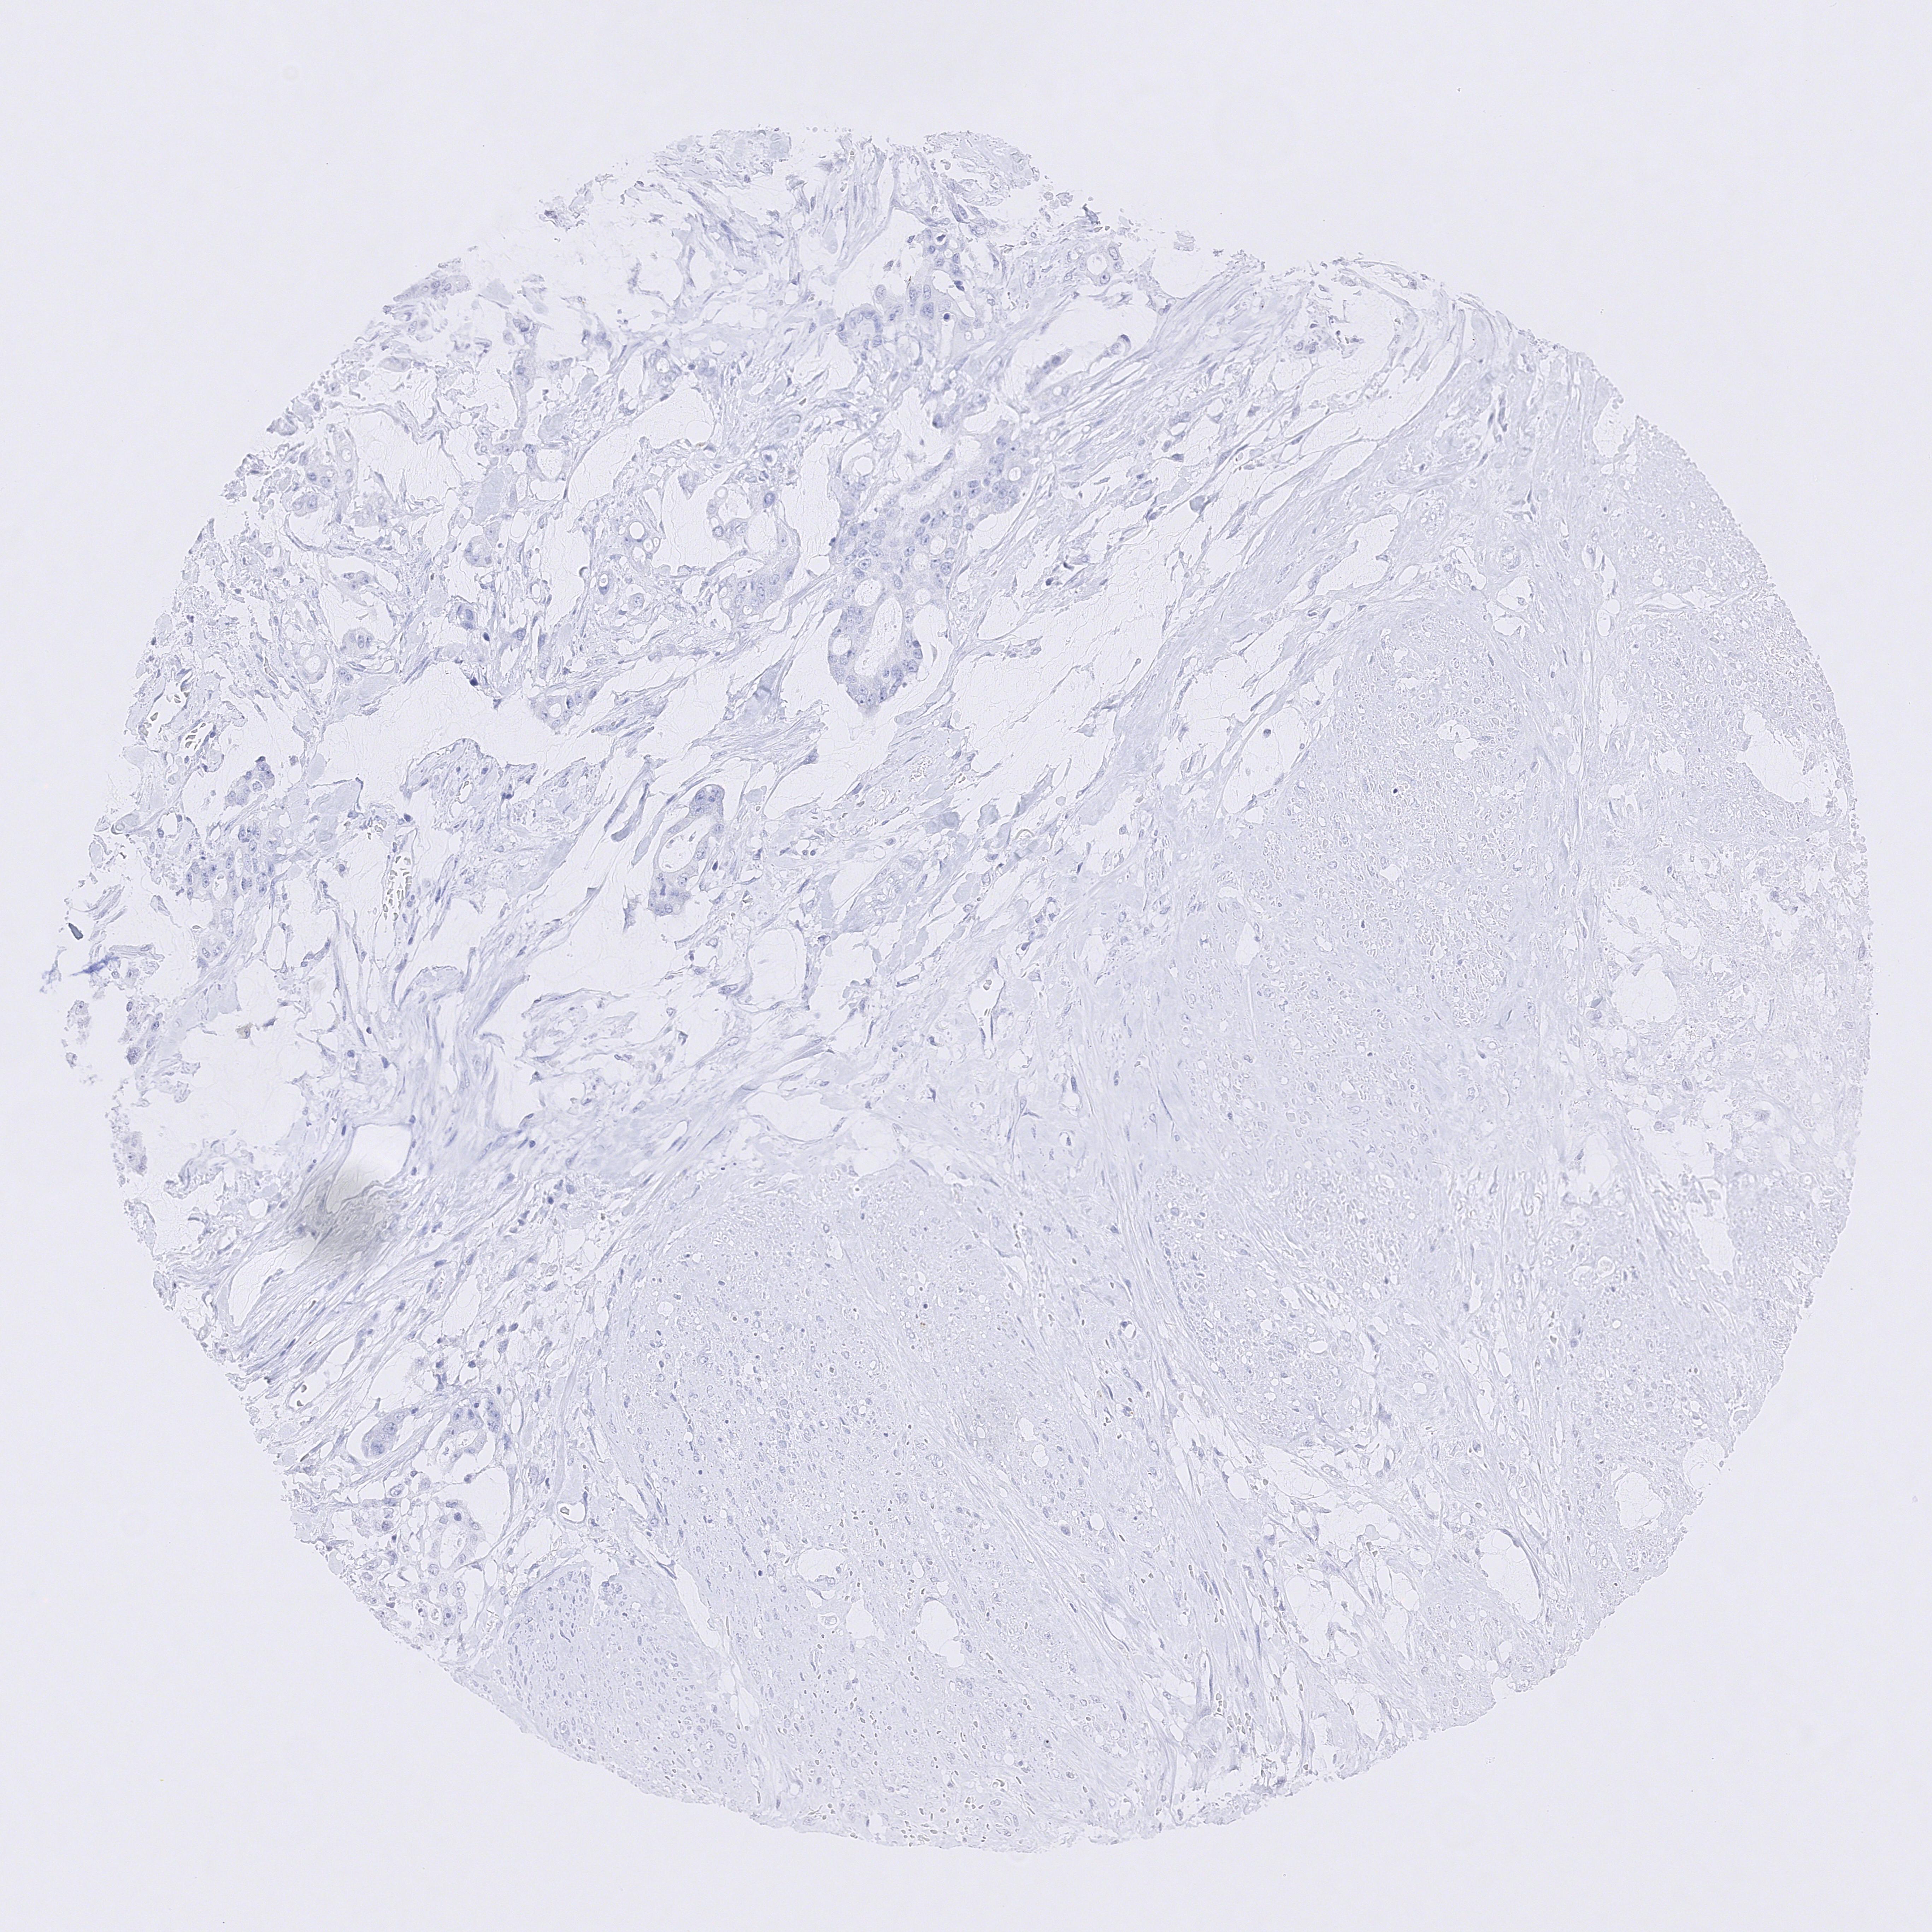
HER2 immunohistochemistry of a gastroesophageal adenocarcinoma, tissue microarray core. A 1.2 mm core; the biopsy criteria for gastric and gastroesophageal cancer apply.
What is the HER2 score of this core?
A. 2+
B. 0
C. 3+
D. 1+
B. 0